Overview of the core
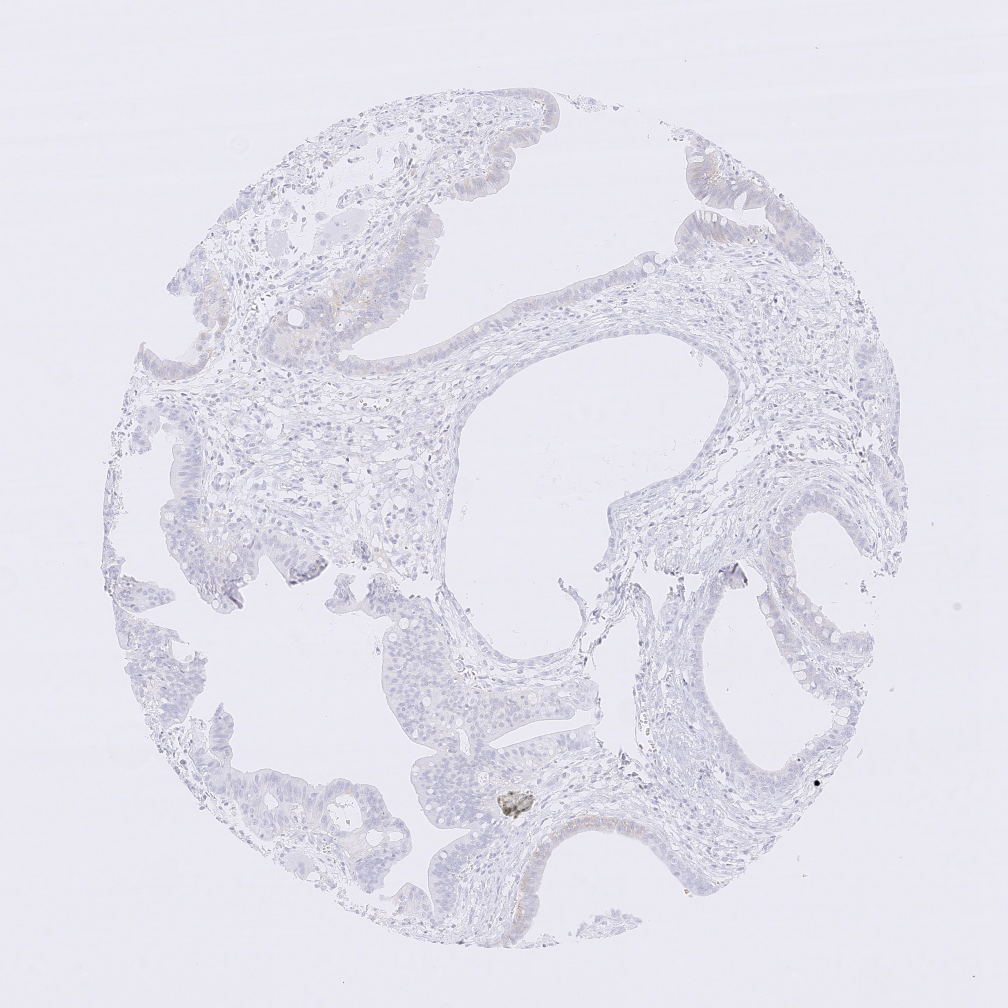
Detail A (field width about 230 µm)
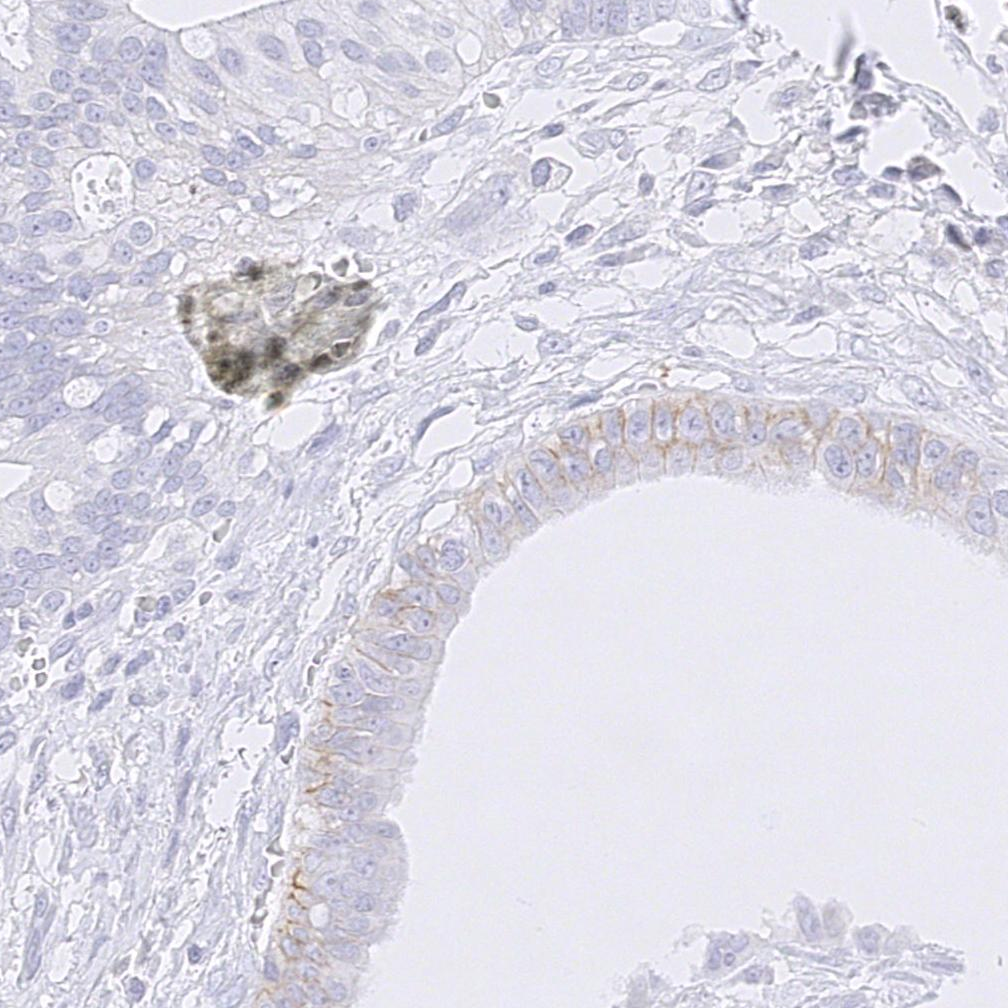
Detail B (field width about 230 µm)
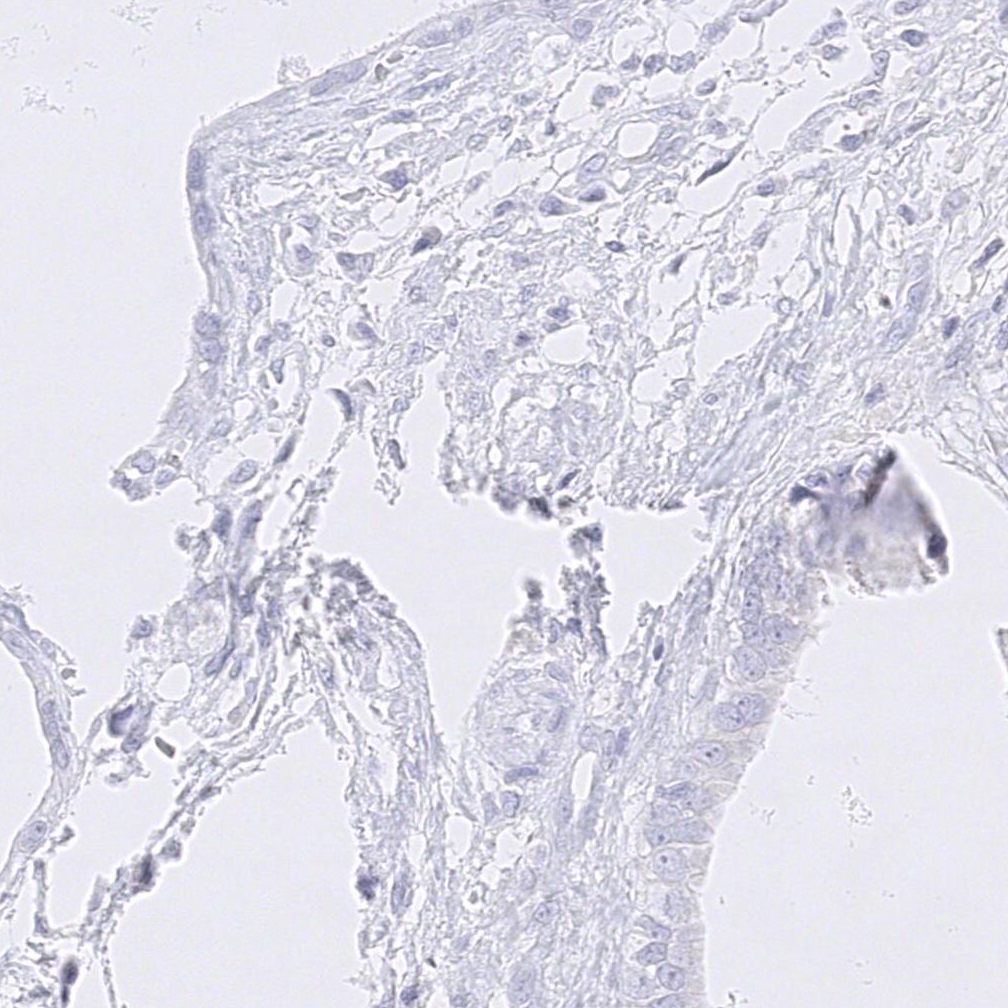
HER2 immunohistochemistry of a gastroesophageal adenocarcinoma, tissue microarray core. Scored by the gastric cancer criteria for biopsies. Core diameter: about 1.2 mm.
HER2 score: 0
Interpretation: negative